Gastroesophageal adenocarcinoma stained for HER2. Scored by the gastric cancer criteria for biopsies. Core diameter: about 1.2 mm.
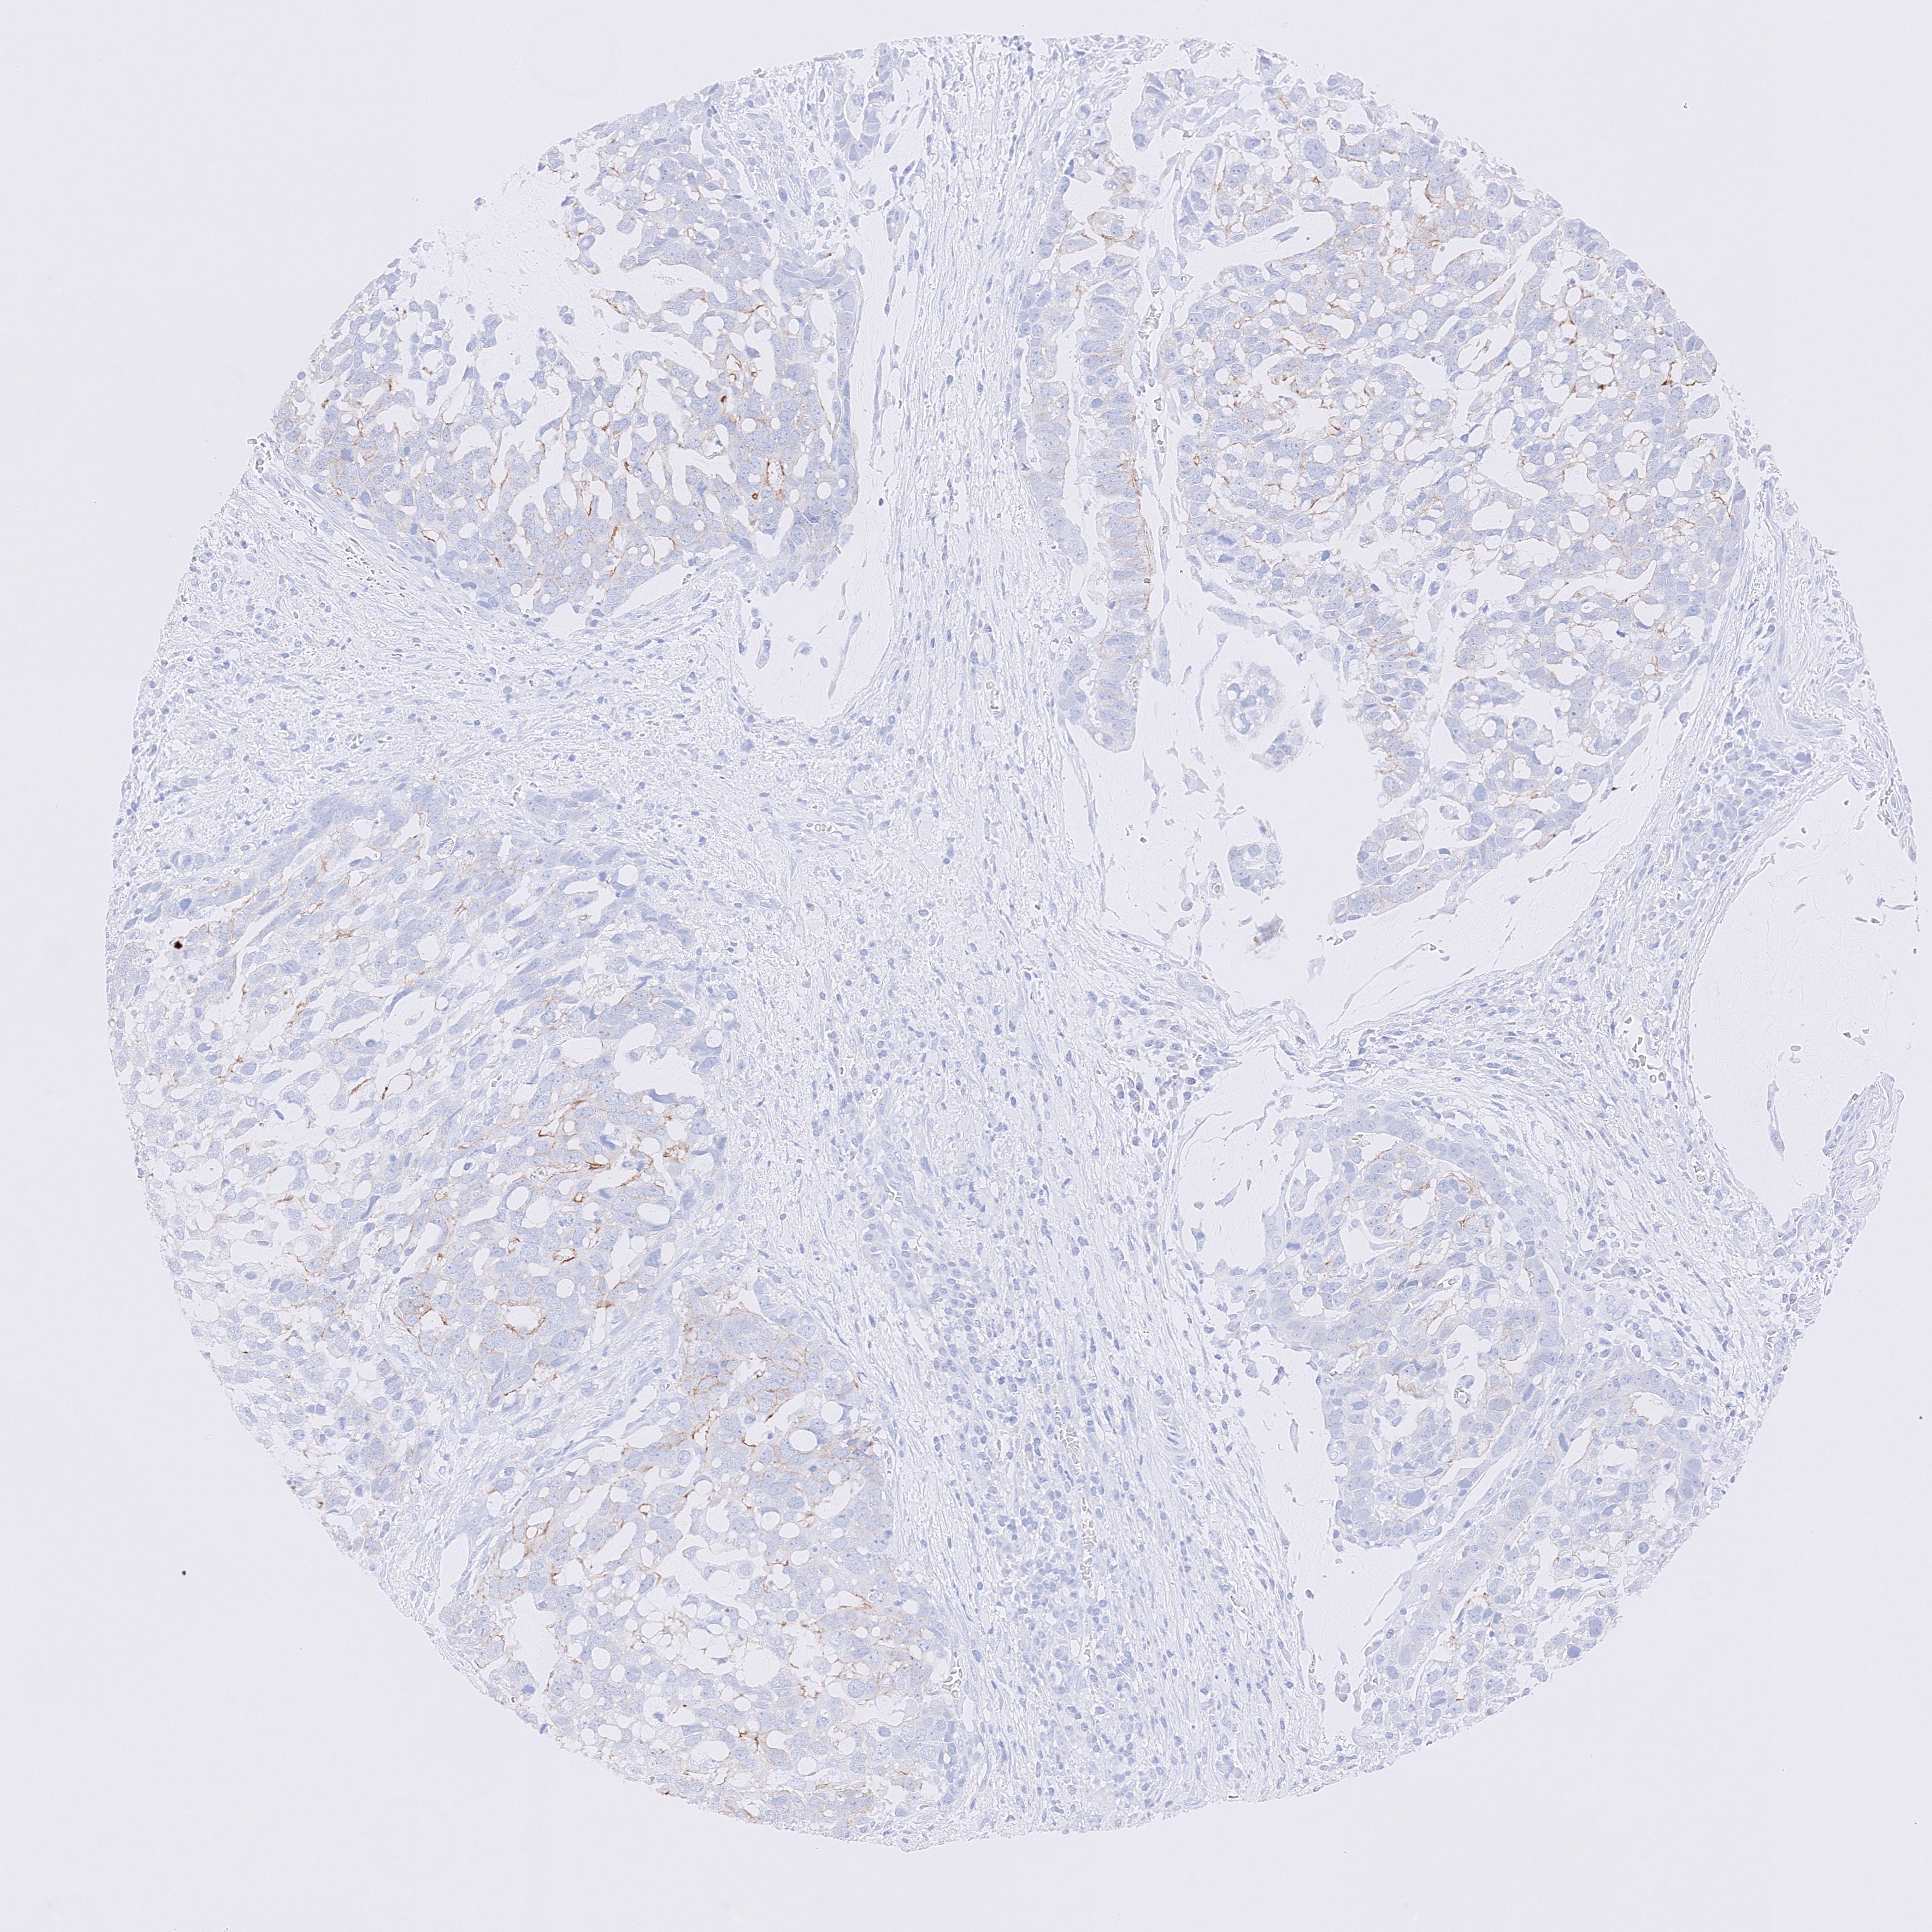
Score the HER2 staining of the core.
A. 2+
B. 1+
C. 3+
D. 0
B. 1+